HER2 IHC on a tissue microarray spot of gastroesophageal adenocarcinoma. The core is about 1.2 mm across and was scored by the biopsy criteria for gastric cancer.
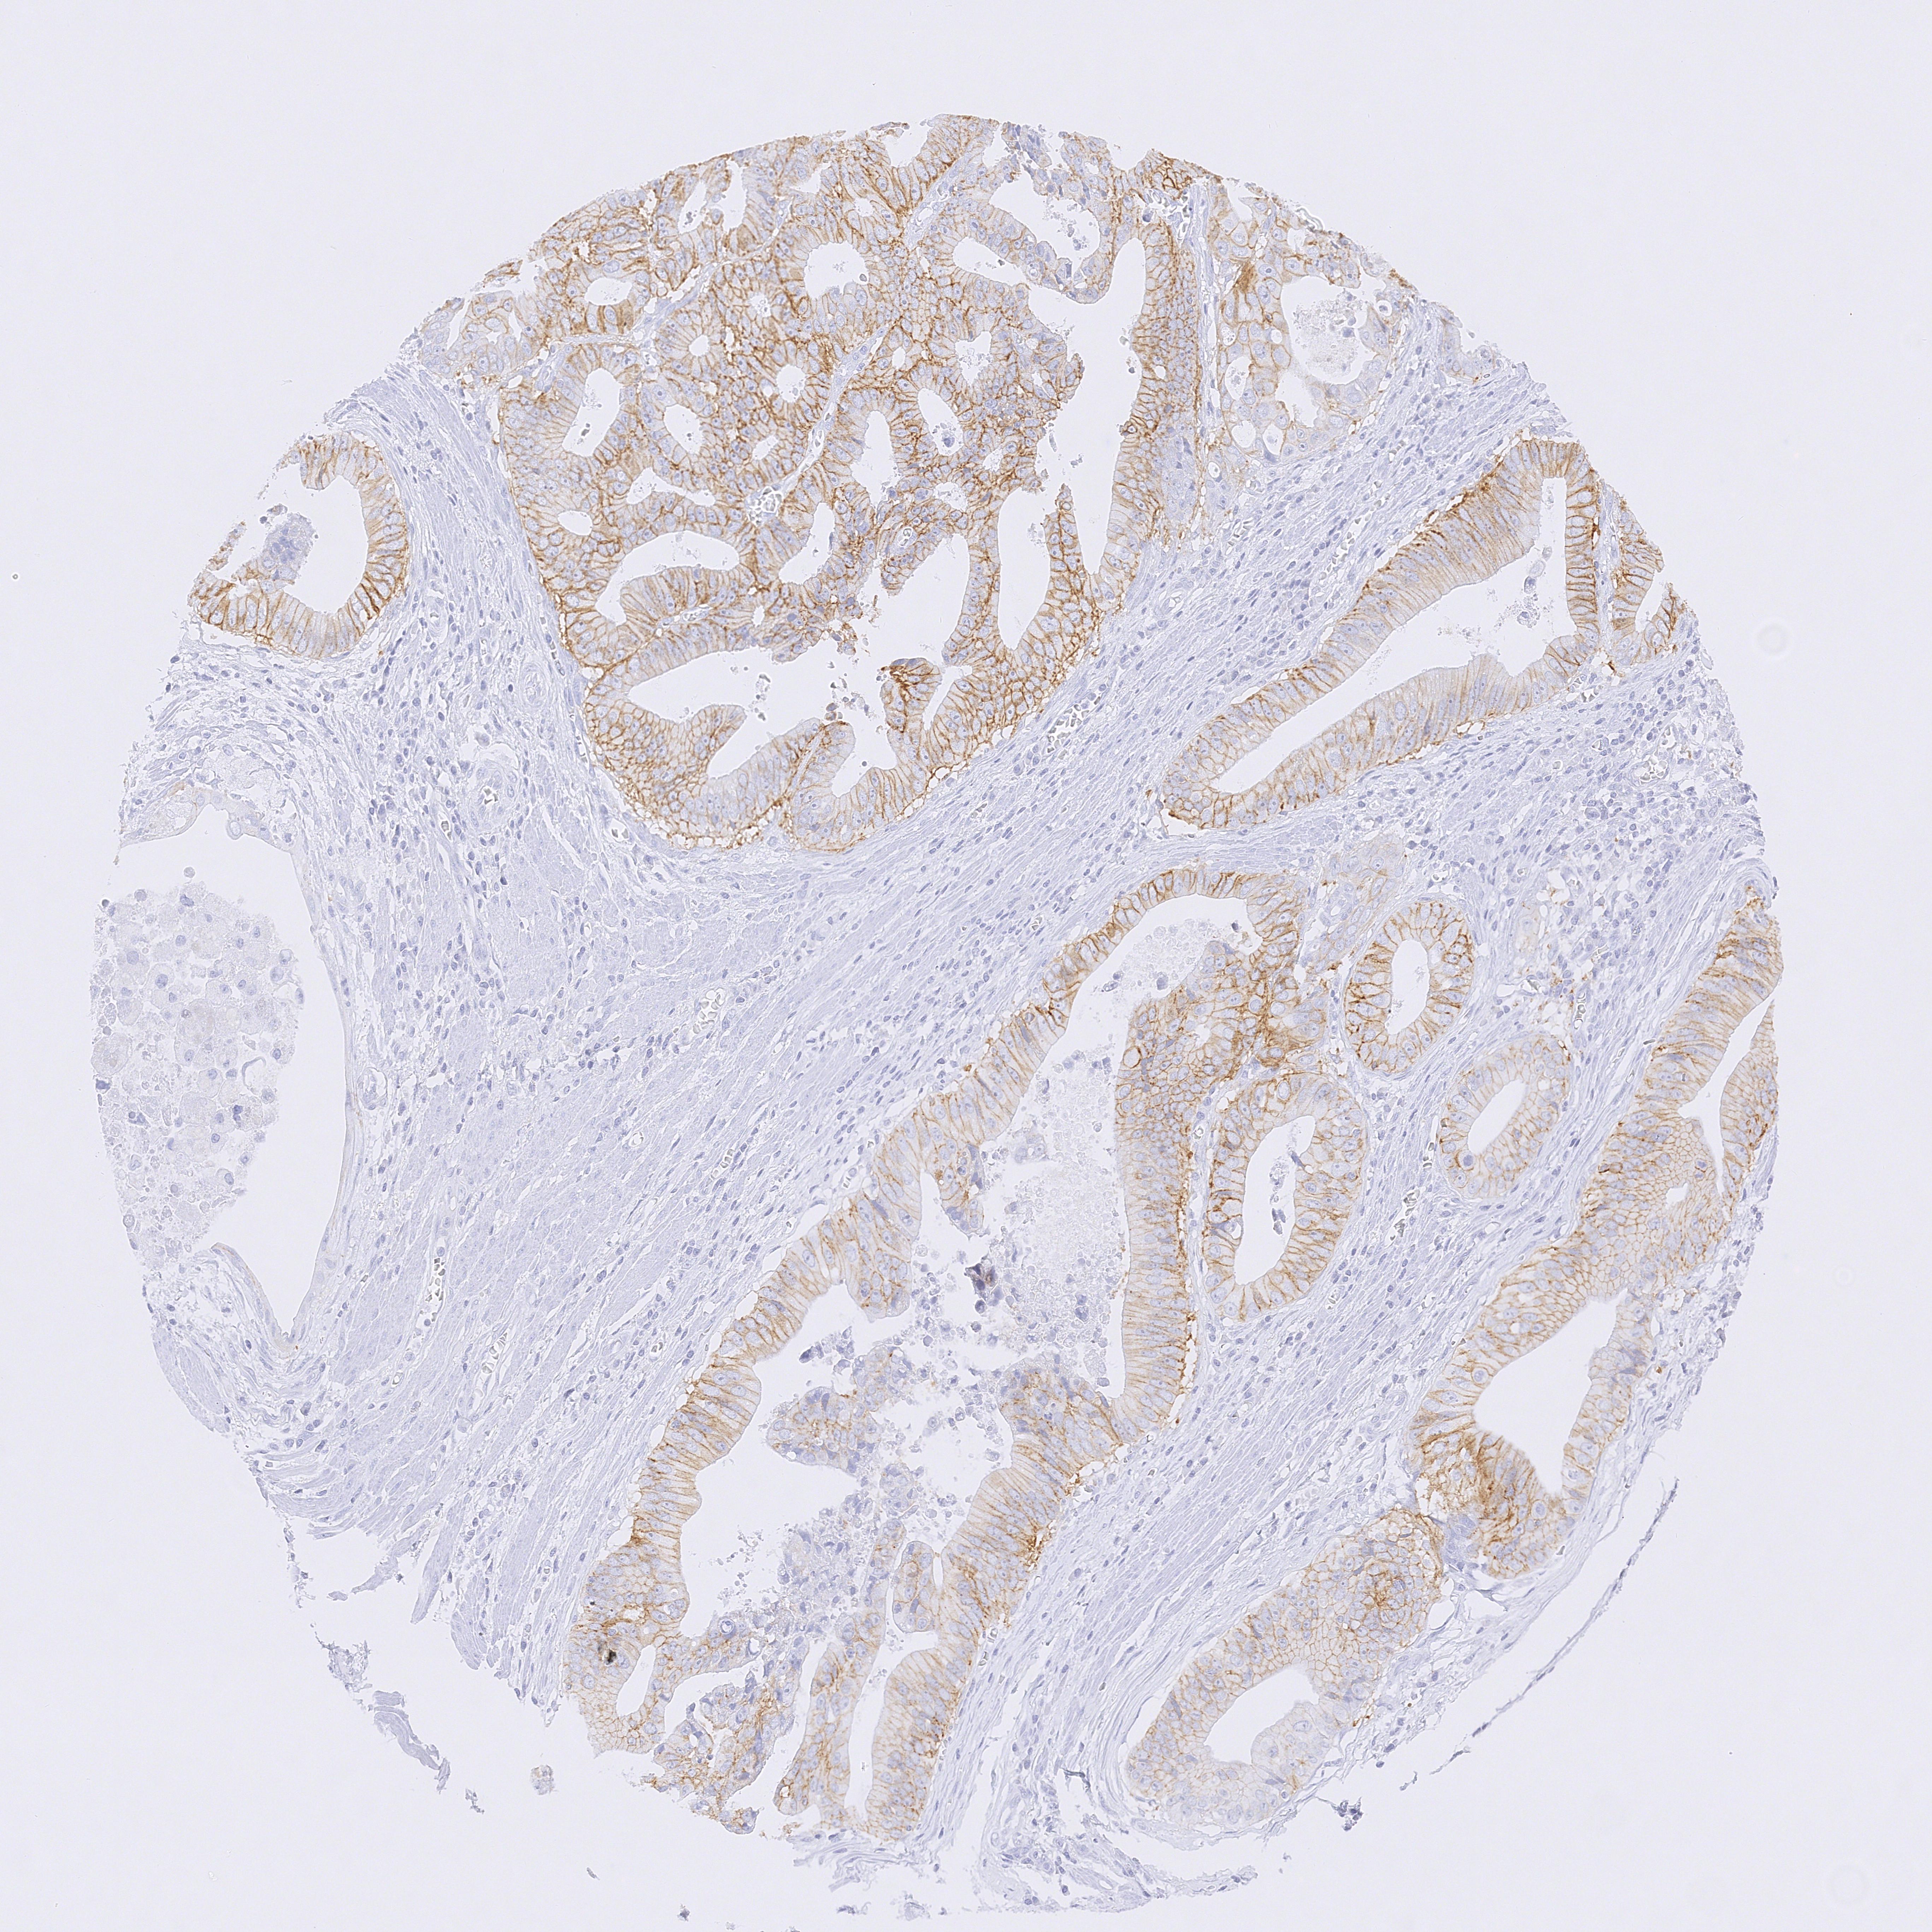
IHC score: 2+
Interpretation: equivocal
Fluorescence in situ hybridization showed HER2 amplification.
Final HER2 status: positive.